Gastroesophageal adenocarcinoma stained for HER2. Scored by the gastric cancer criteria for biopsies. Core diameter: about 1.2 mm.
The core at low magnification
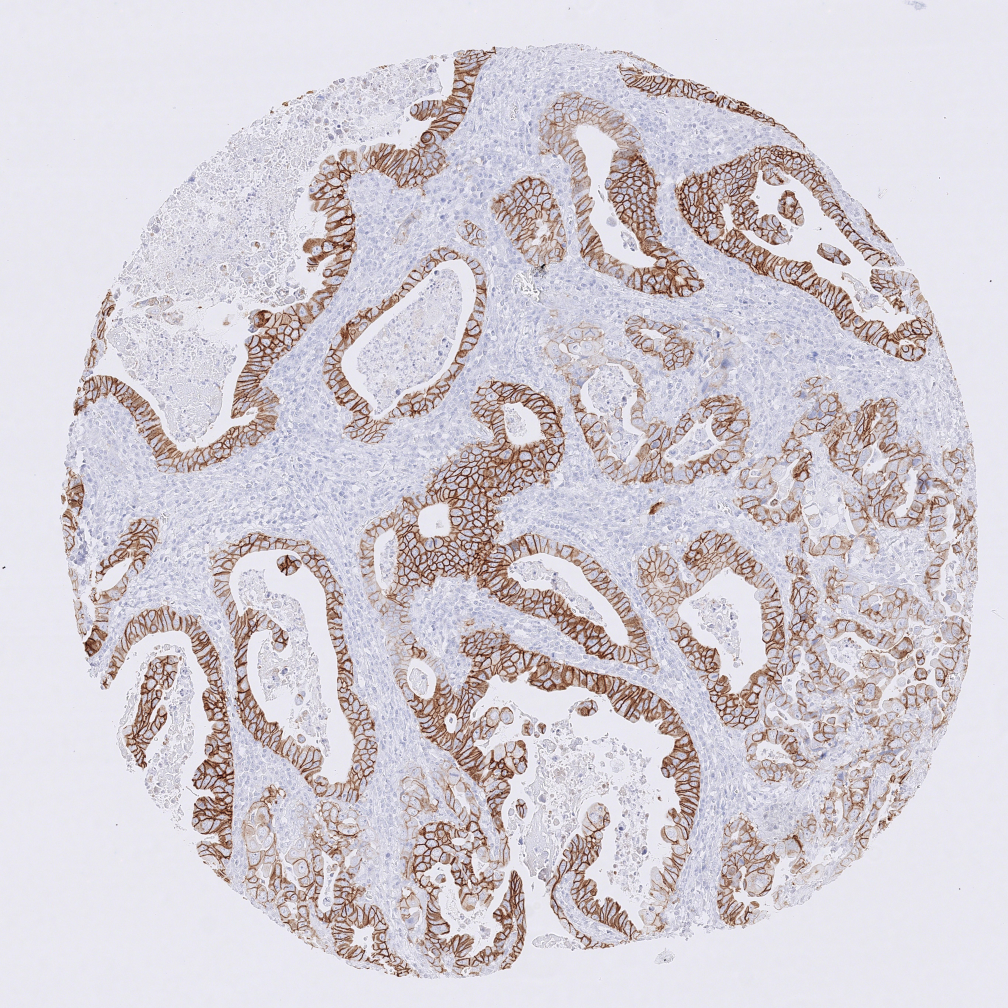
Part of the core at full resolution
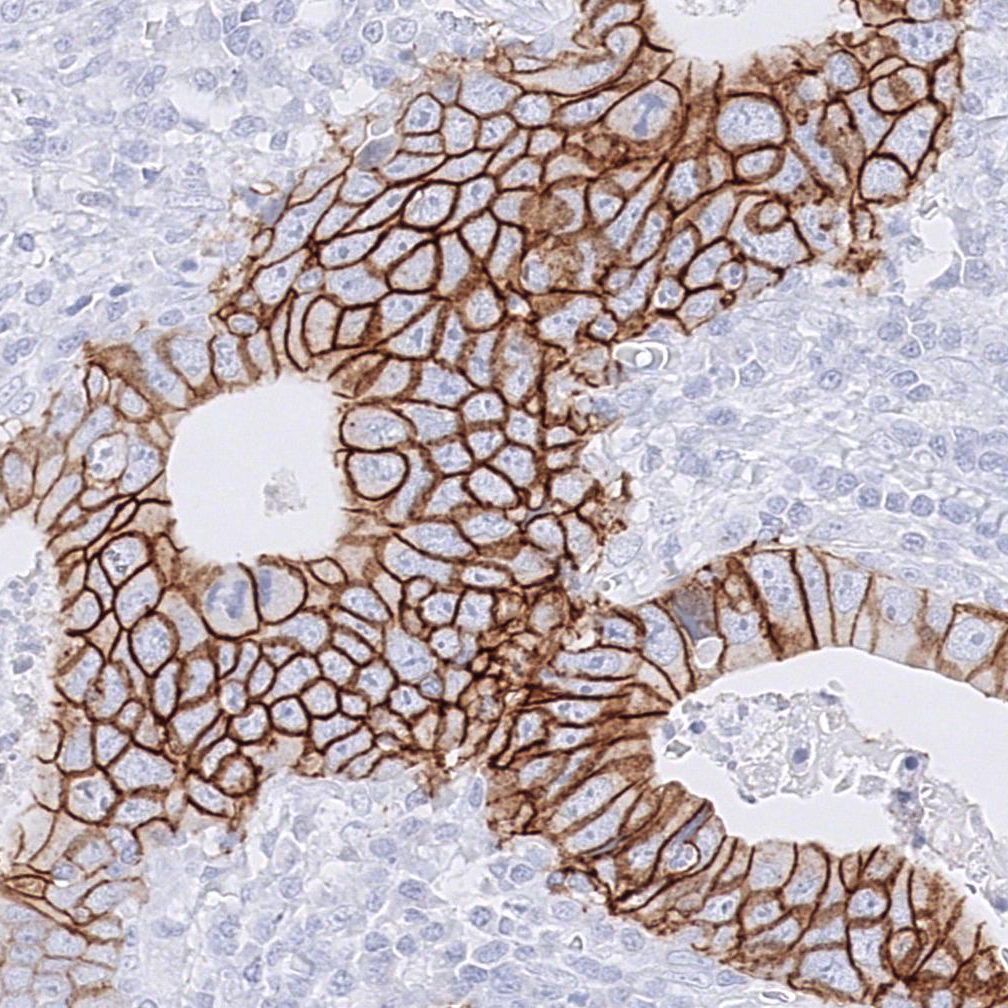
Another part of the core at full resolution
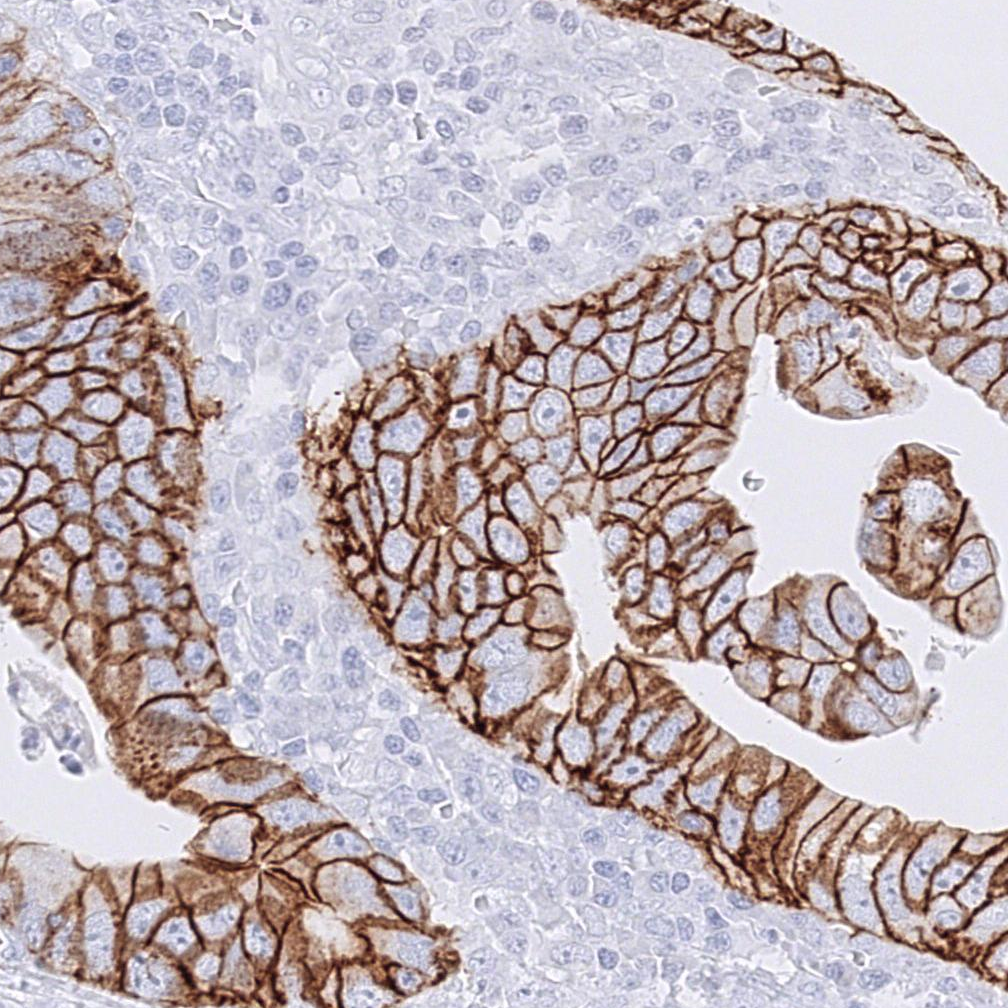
HER2 IHC score 3+, defined as strong complete, basolateral or lateral membrane staining in a group of at least 5 tumor cells. The result is positive.